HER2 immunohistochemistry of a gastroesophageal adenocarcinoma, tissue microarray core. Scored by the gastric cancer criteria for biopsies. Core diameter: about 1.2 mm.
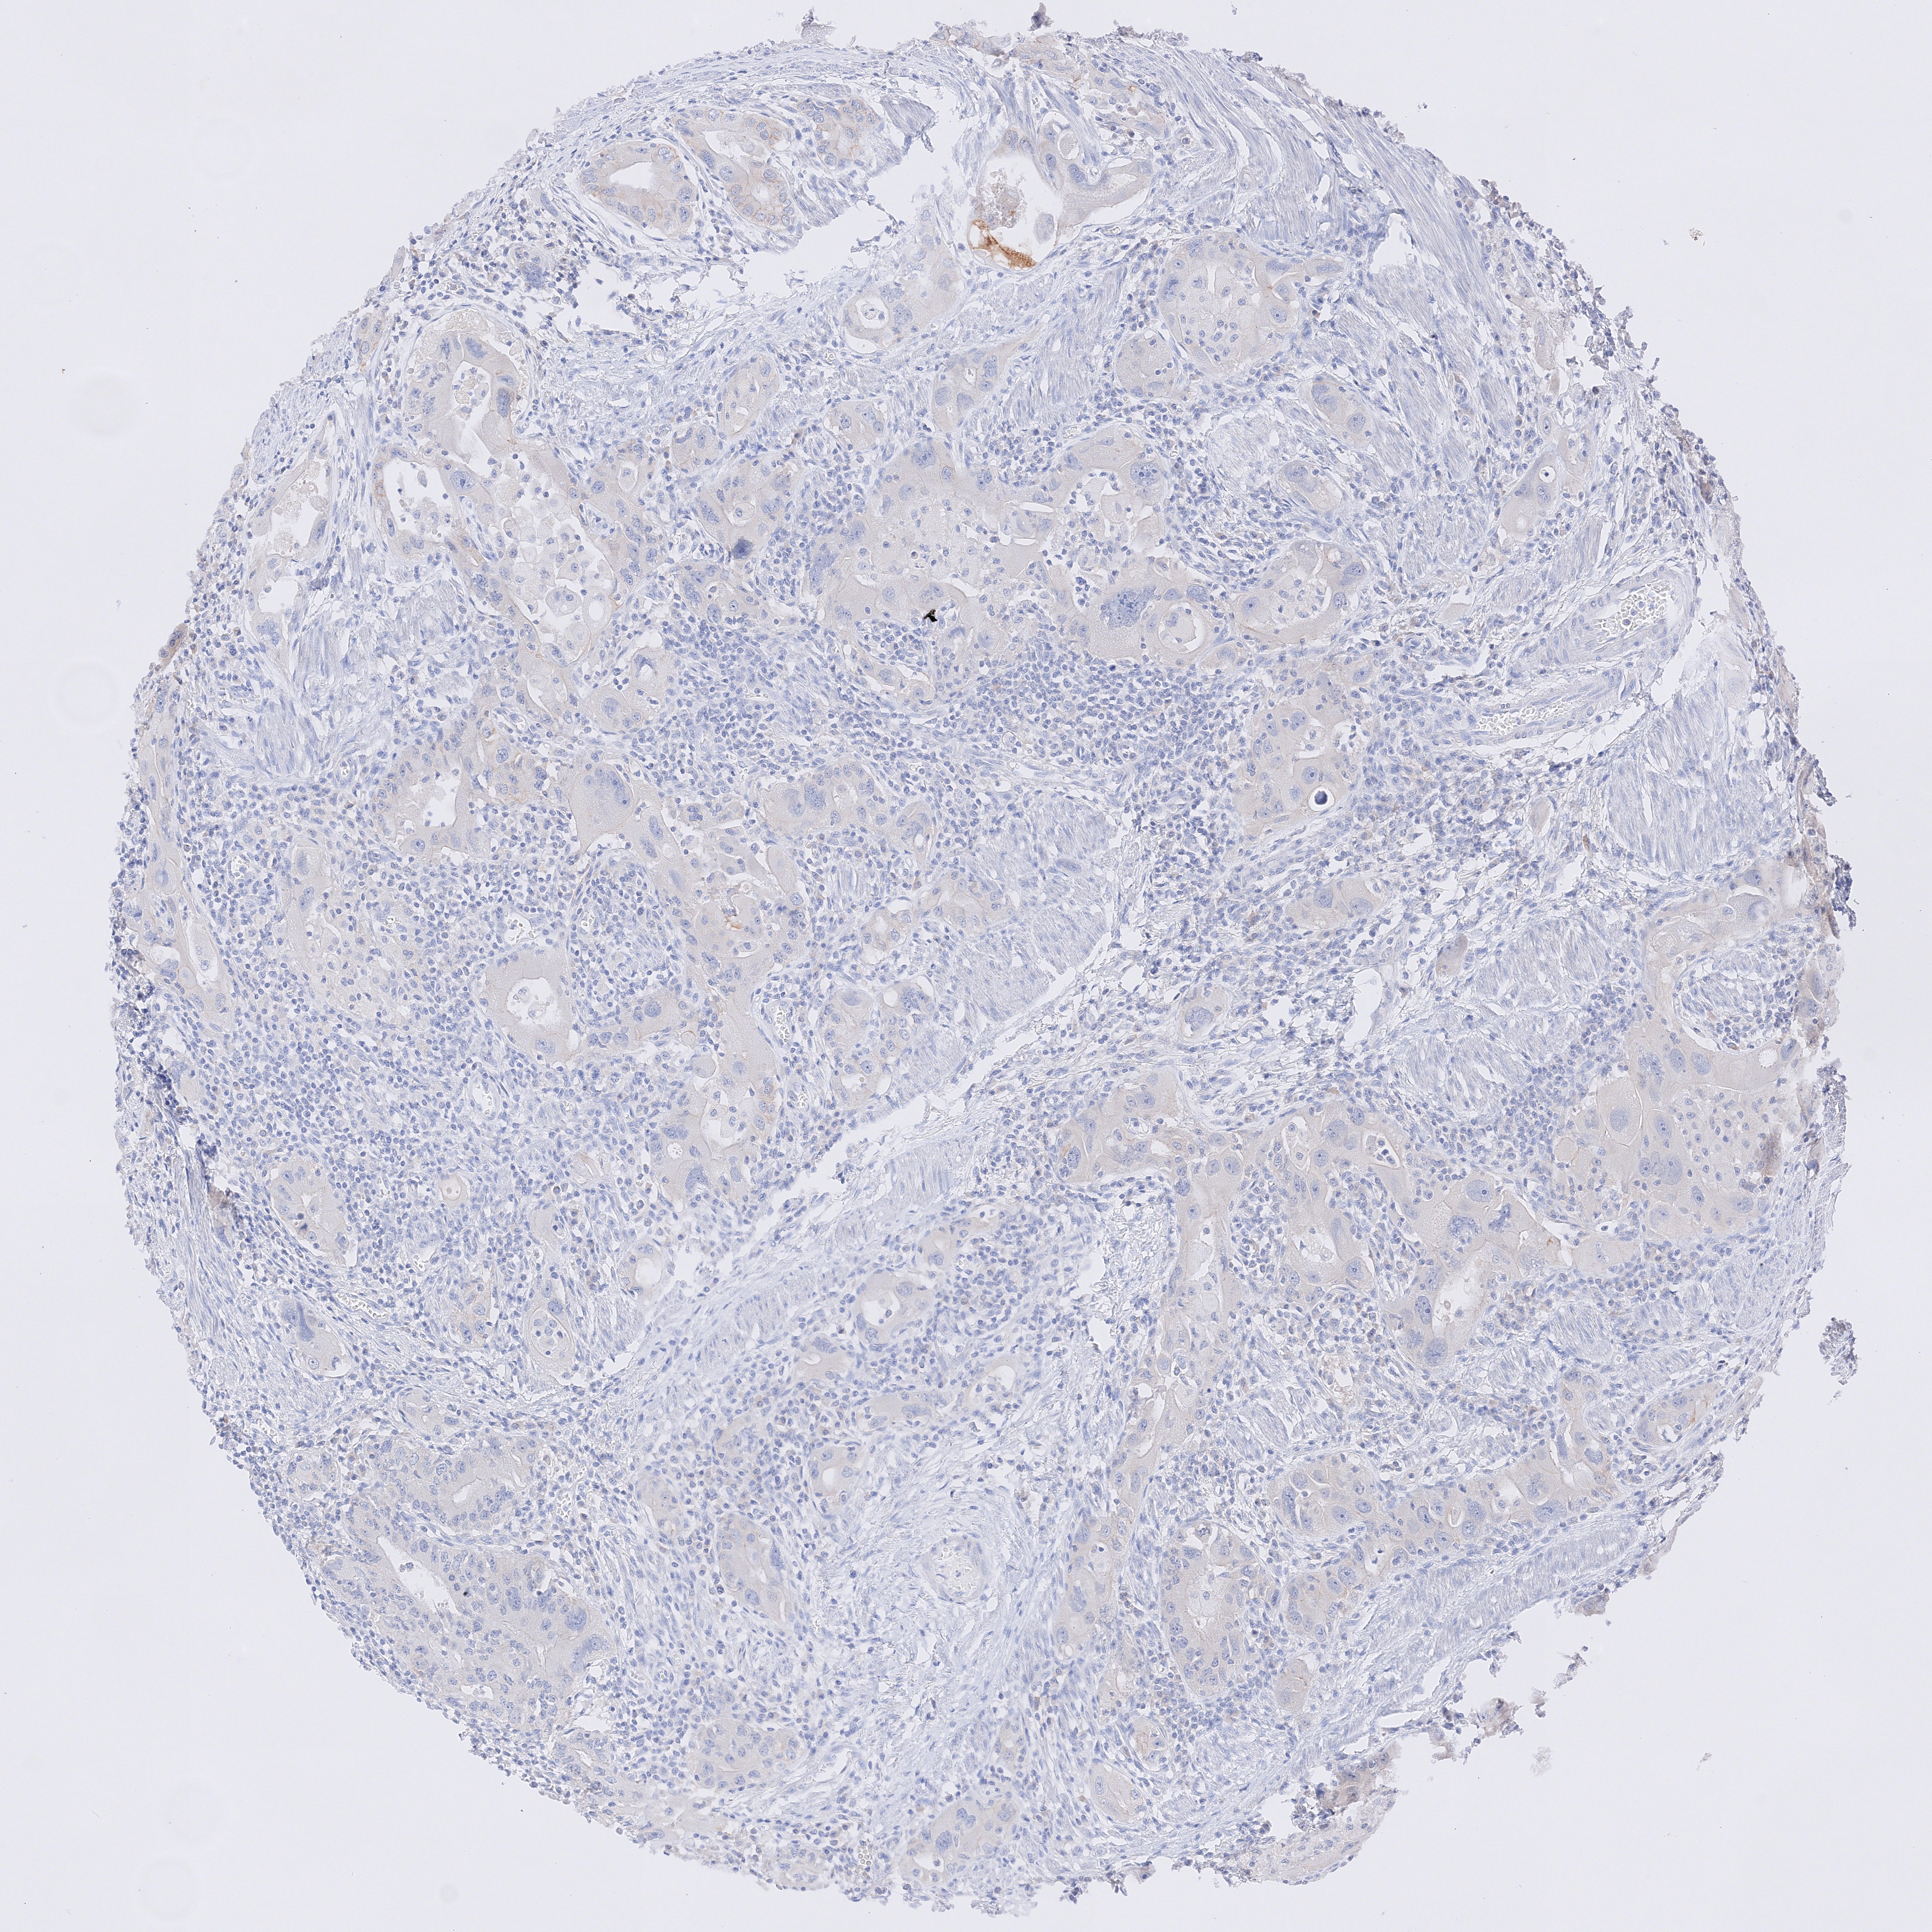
This core's HER2 status is negative.